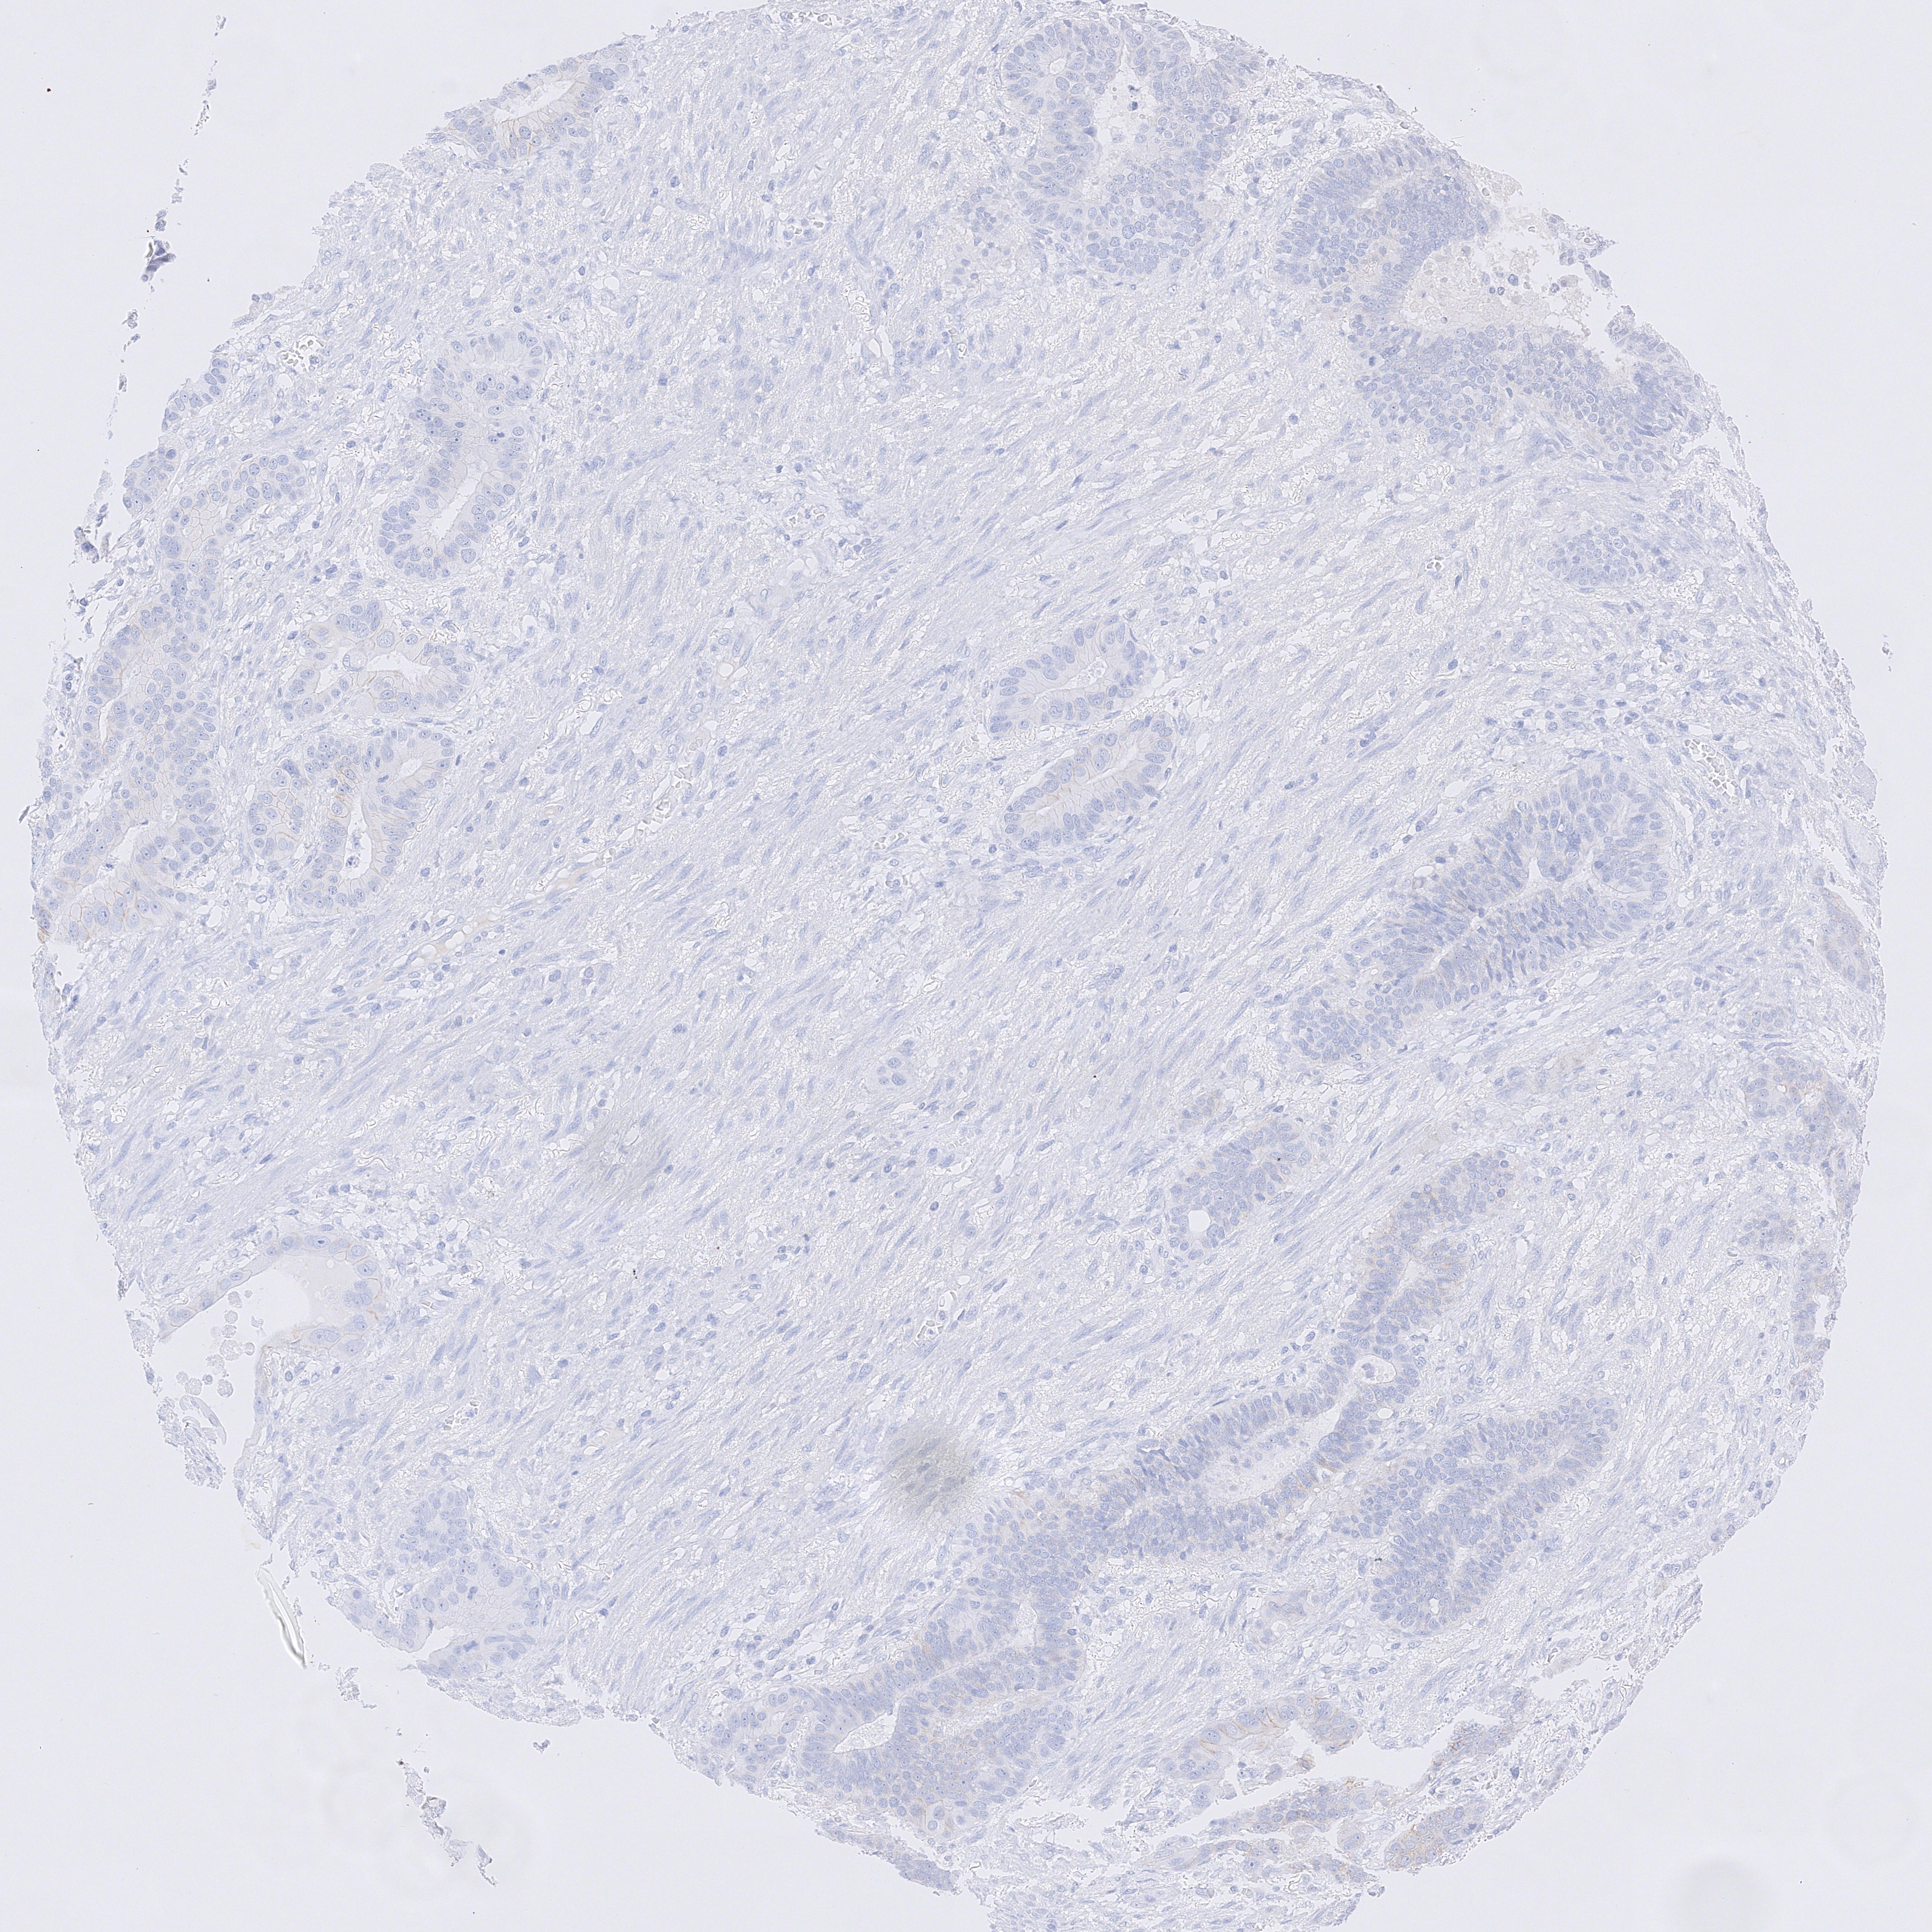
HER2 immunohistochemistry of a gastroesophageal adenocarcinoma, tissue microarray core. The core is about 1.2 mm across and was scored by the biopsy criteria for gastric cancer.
HER2 status: negative